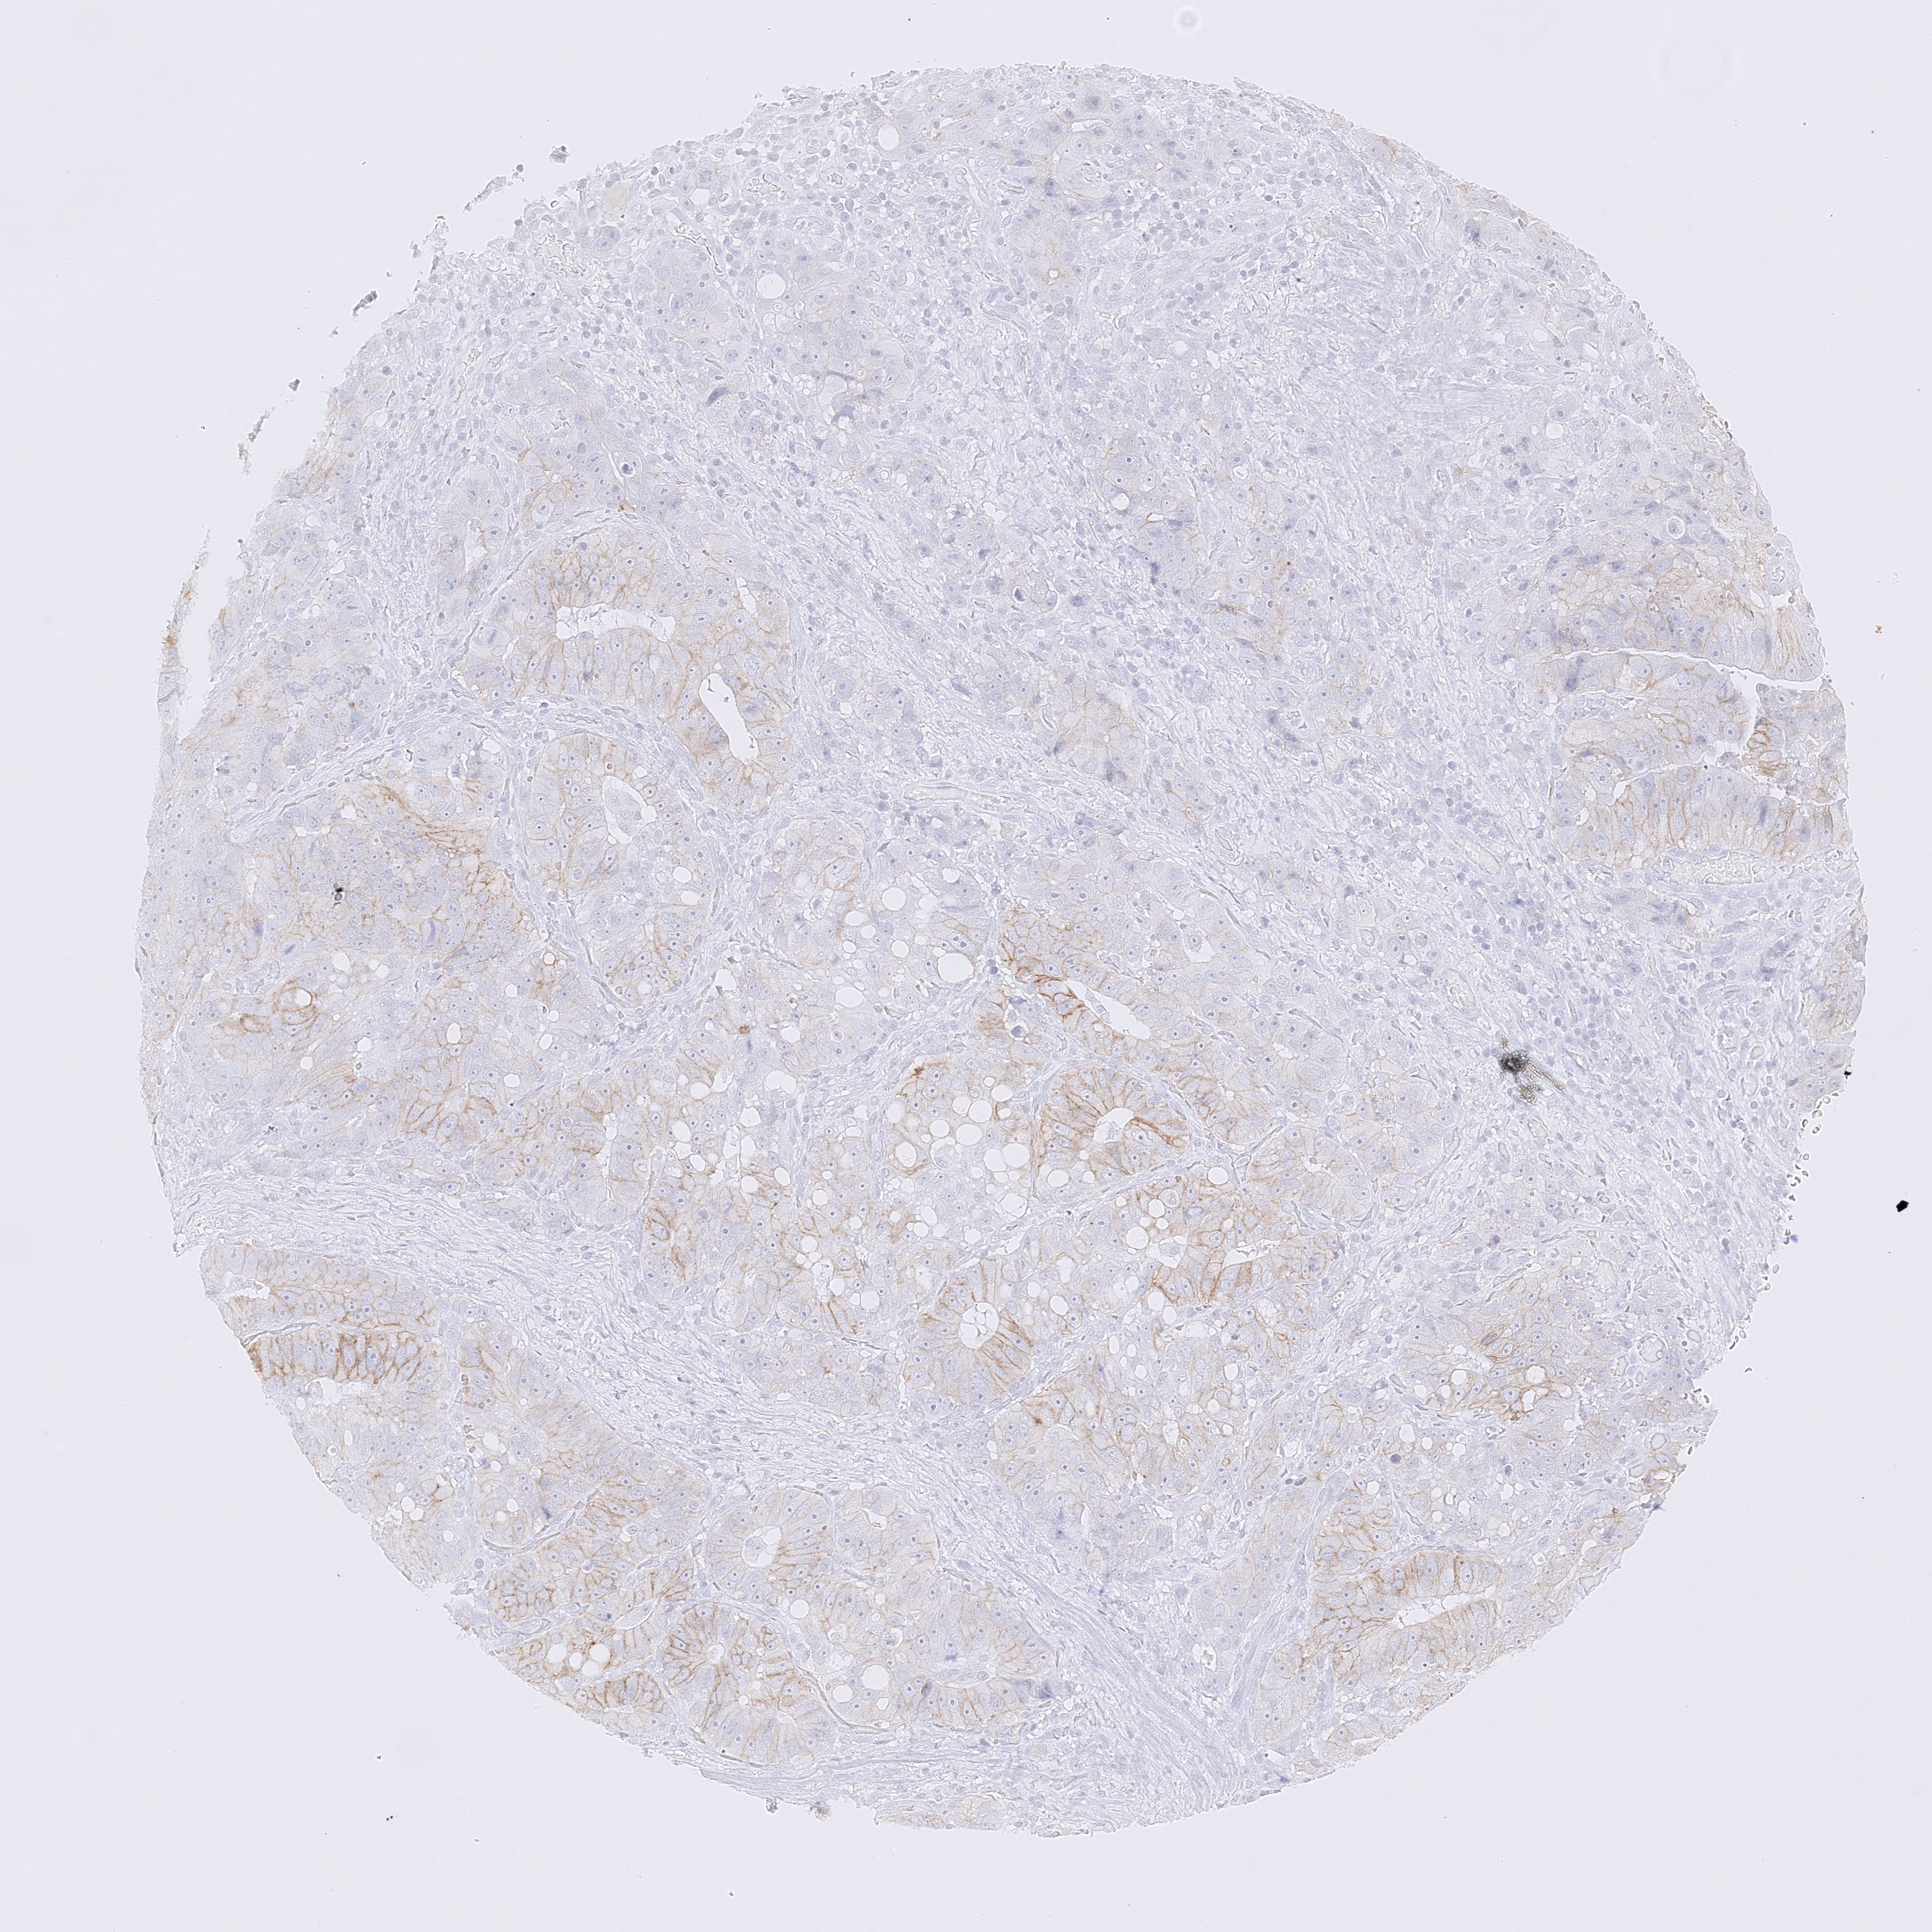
Tissue core of gastroesophageal adenocarcinoma, HER2 immunostain.
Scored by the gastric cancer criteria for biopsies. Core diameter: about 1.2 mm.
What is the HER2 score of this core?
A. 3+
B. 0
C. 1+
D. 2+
D. 2+
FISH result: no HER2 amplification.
Final HER2 status: negative.